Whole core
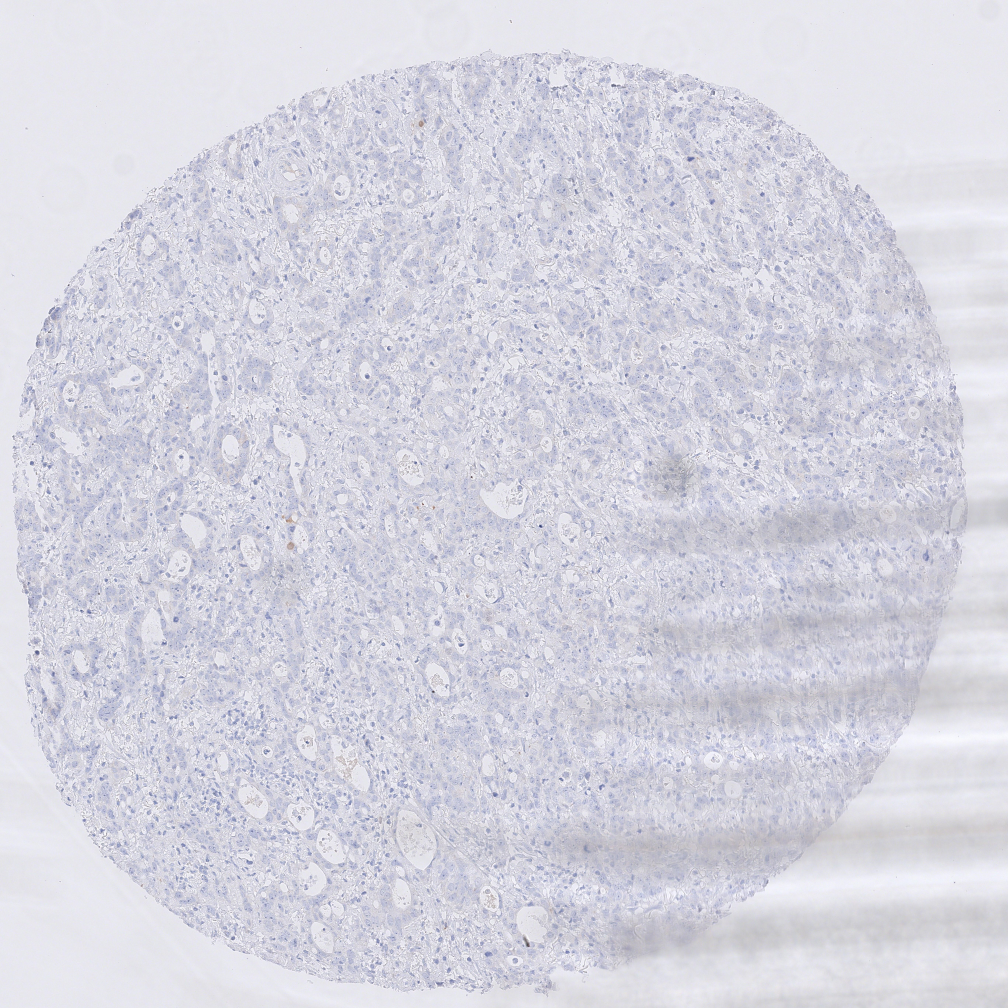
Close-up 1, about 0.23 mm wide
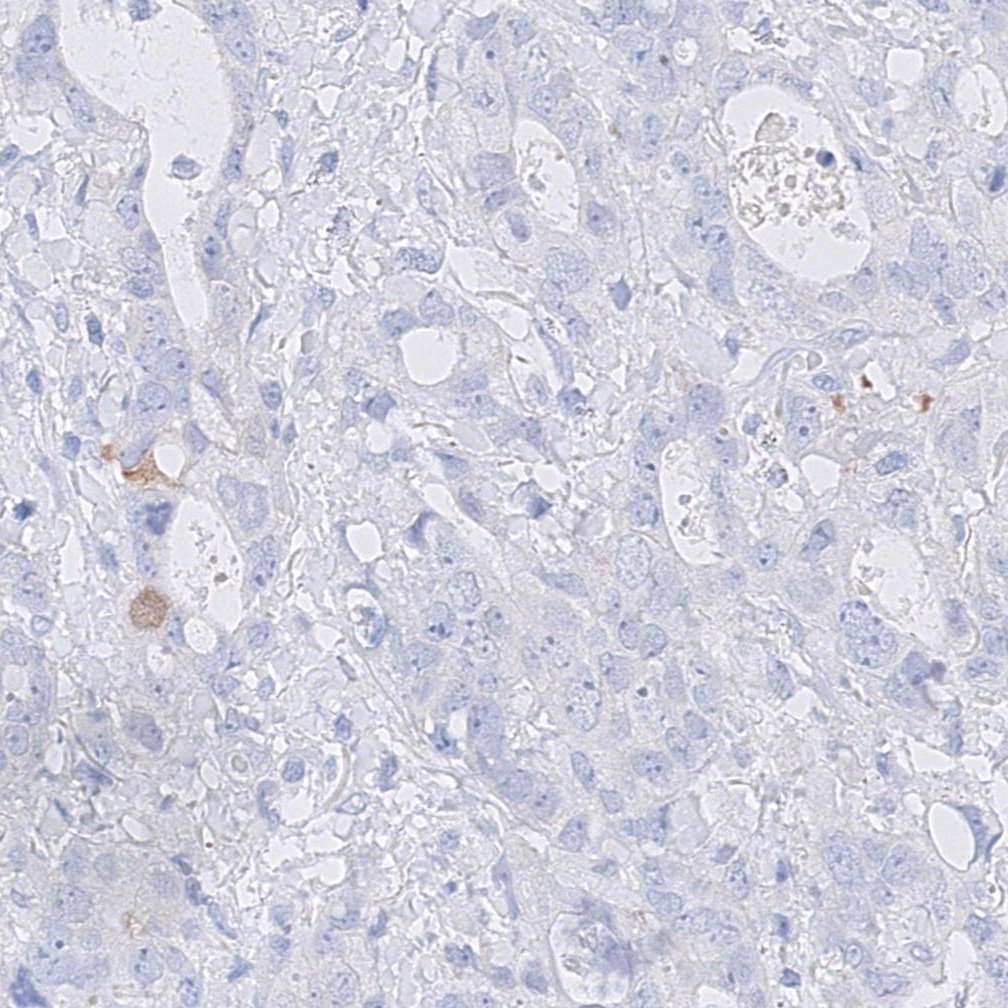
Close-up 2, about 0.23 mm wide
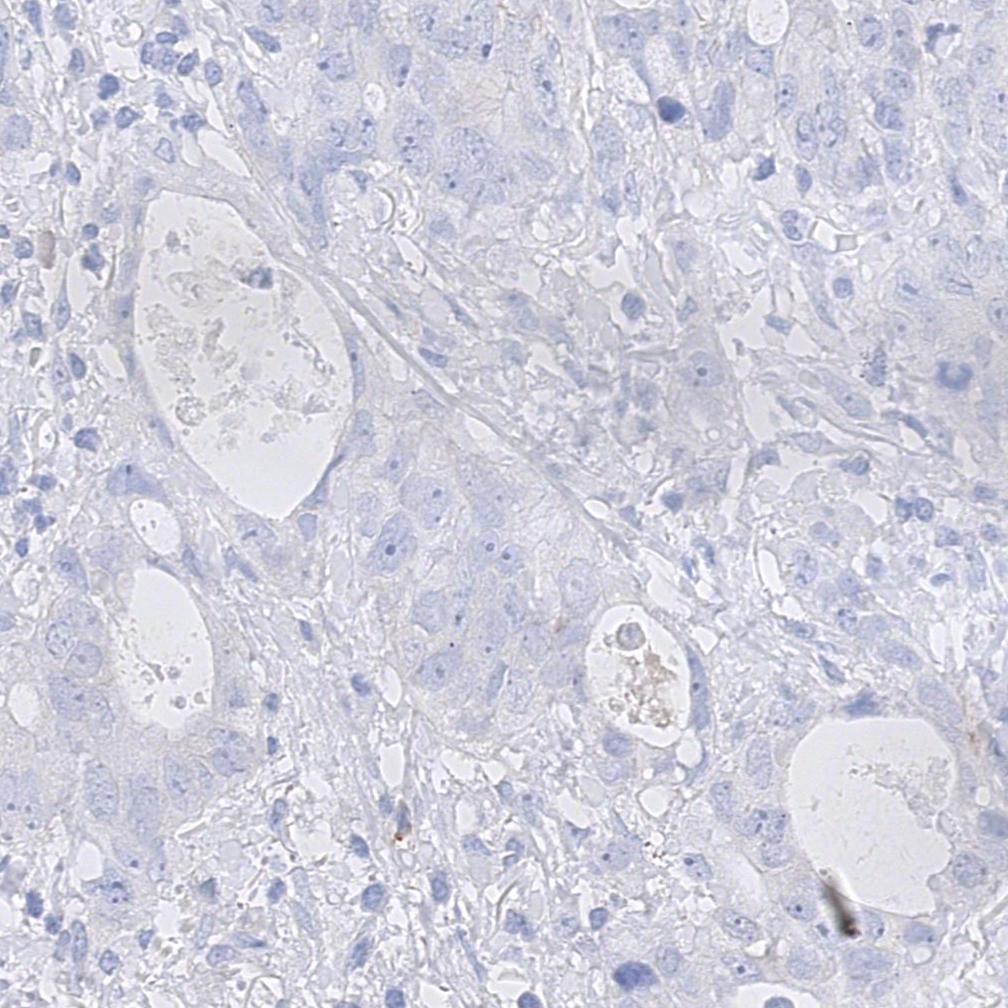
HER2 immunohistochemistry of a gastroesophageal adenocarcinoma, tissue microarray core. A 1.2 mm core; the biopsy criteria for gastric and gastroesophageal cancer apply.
{"her2_status": "negative"}